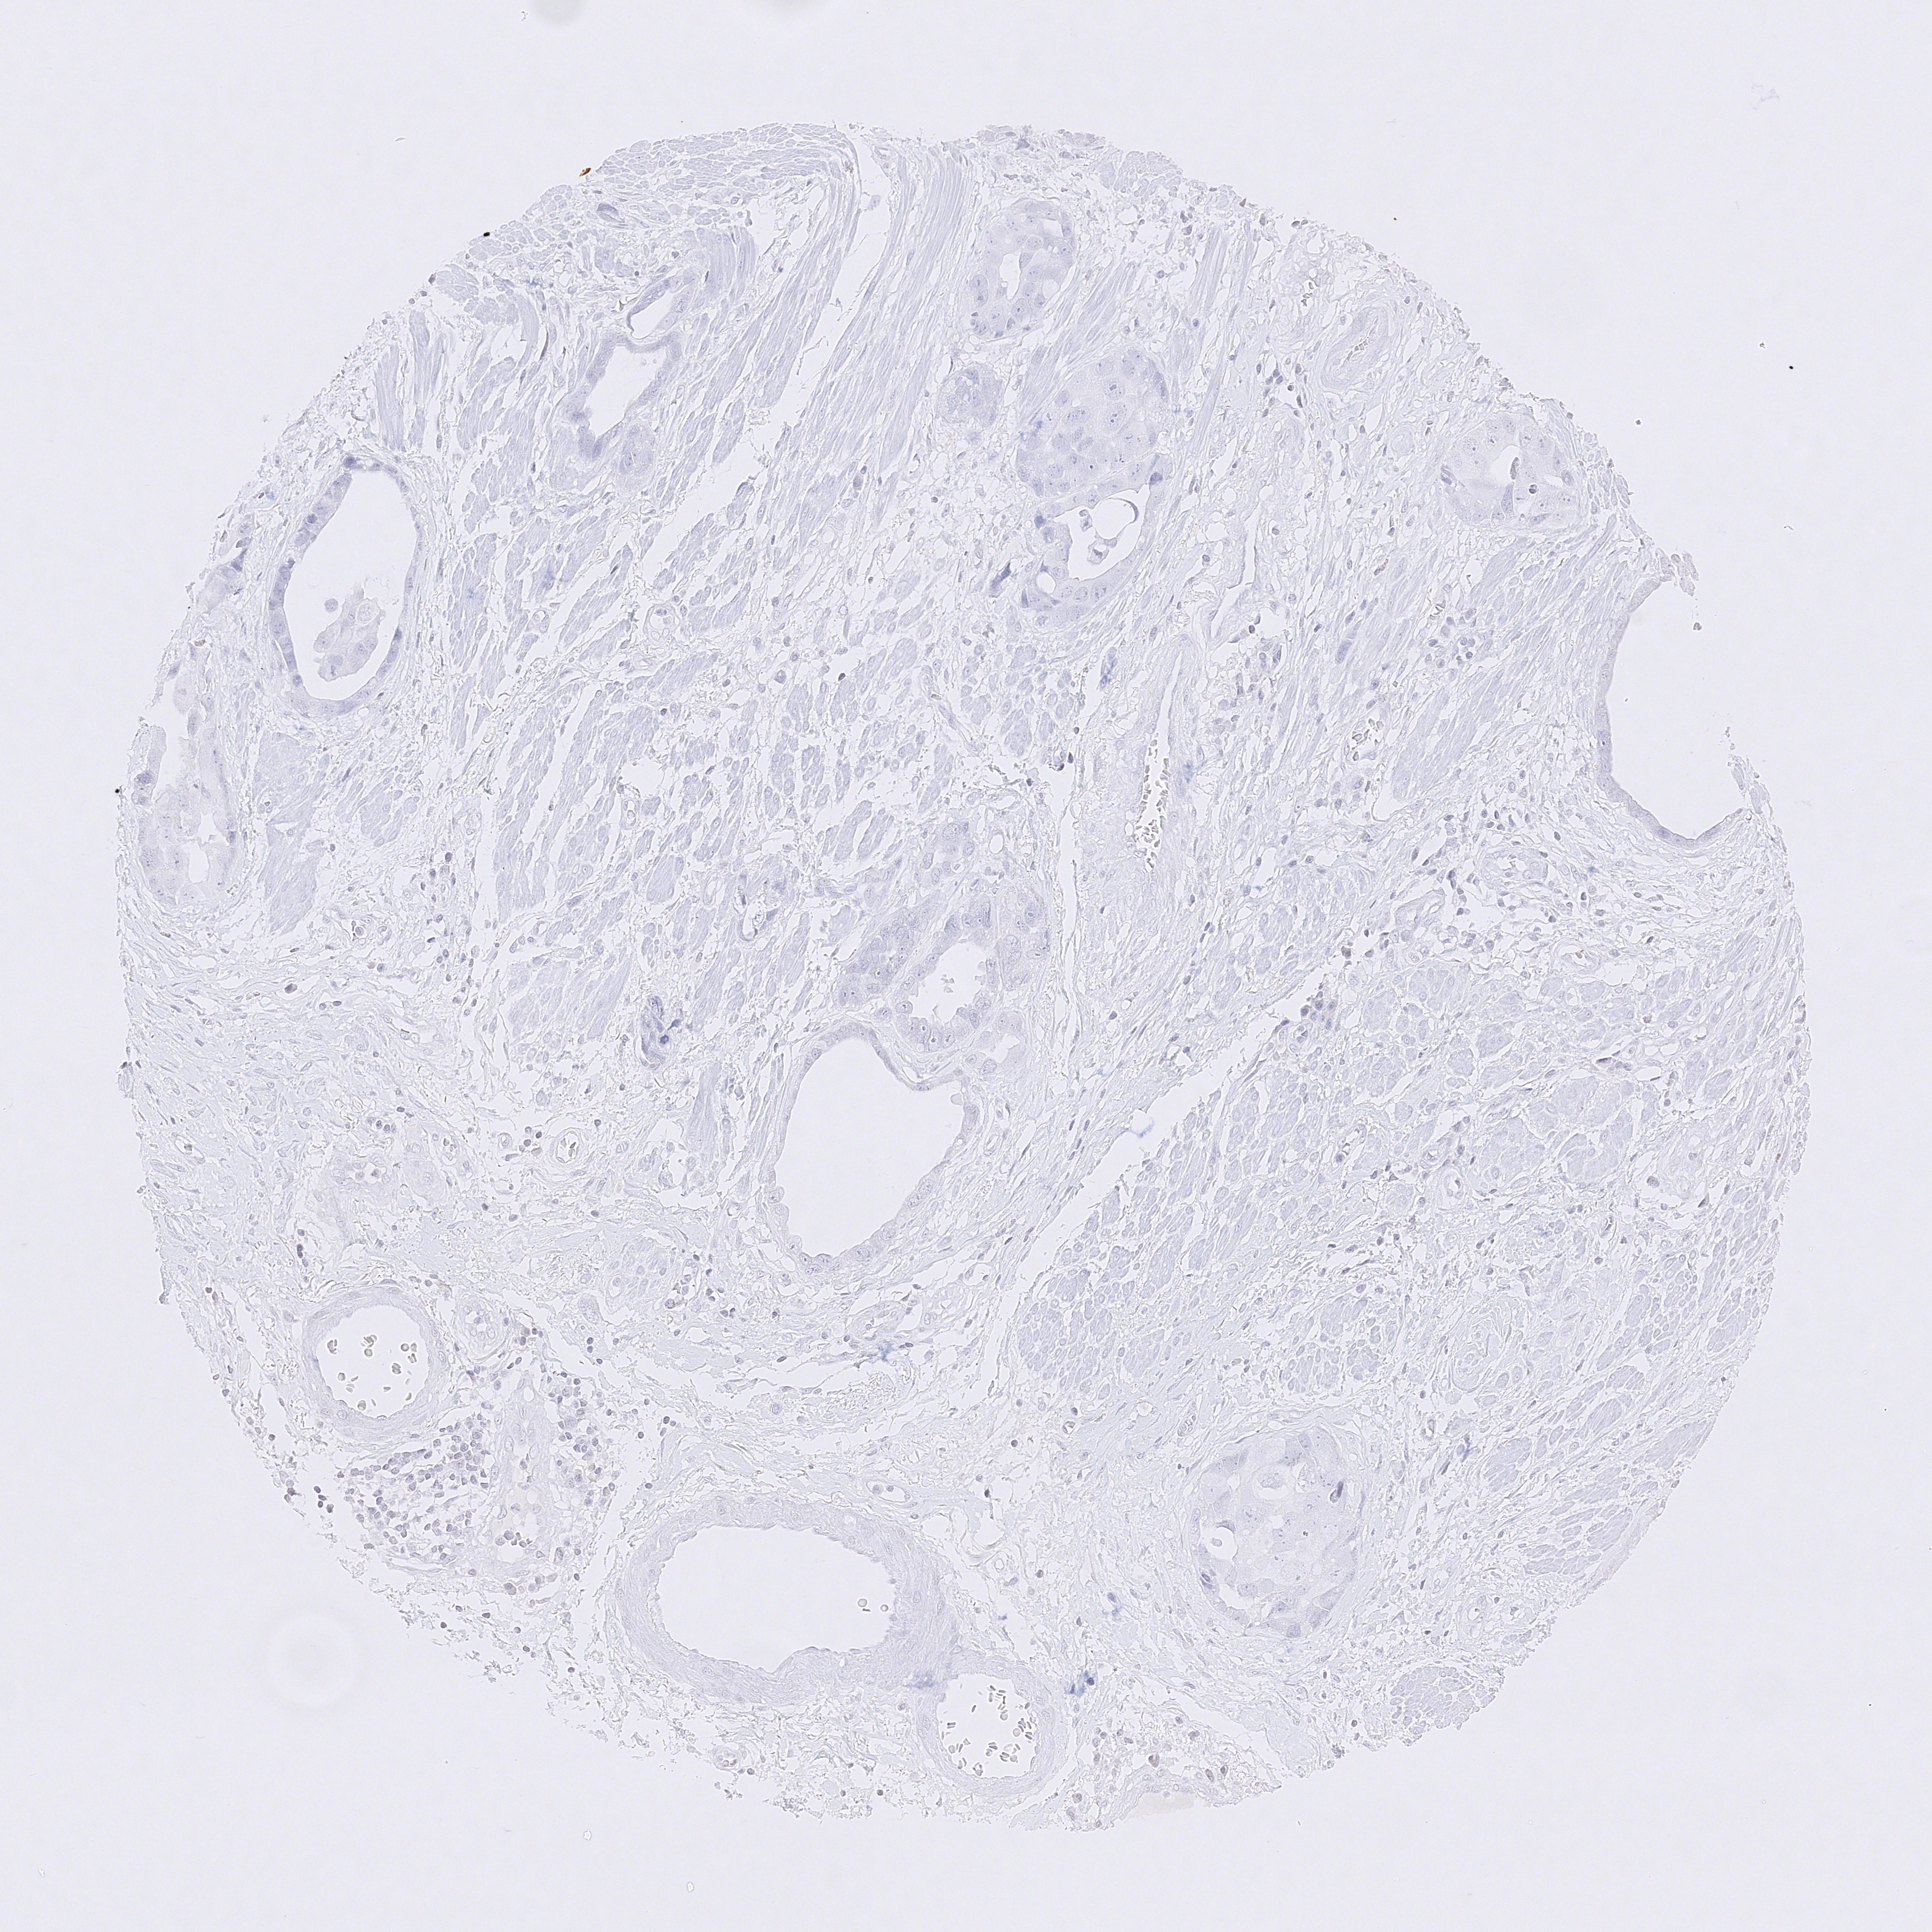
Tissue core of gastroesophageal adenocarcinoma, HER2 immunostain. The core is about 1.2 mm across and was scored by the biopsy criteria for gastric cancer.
HER2 score 0, defined as no membrane staining, or staining in fewer than 5 tumor cells. The result is negative.